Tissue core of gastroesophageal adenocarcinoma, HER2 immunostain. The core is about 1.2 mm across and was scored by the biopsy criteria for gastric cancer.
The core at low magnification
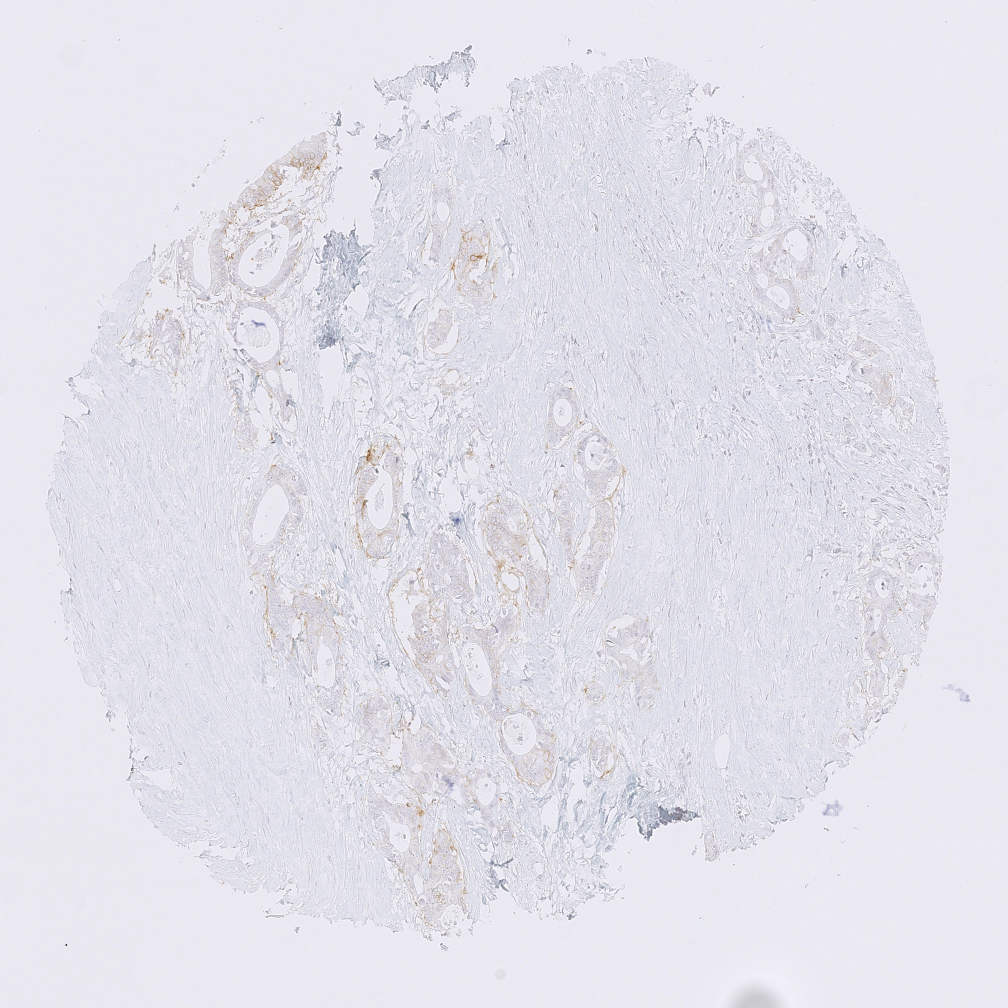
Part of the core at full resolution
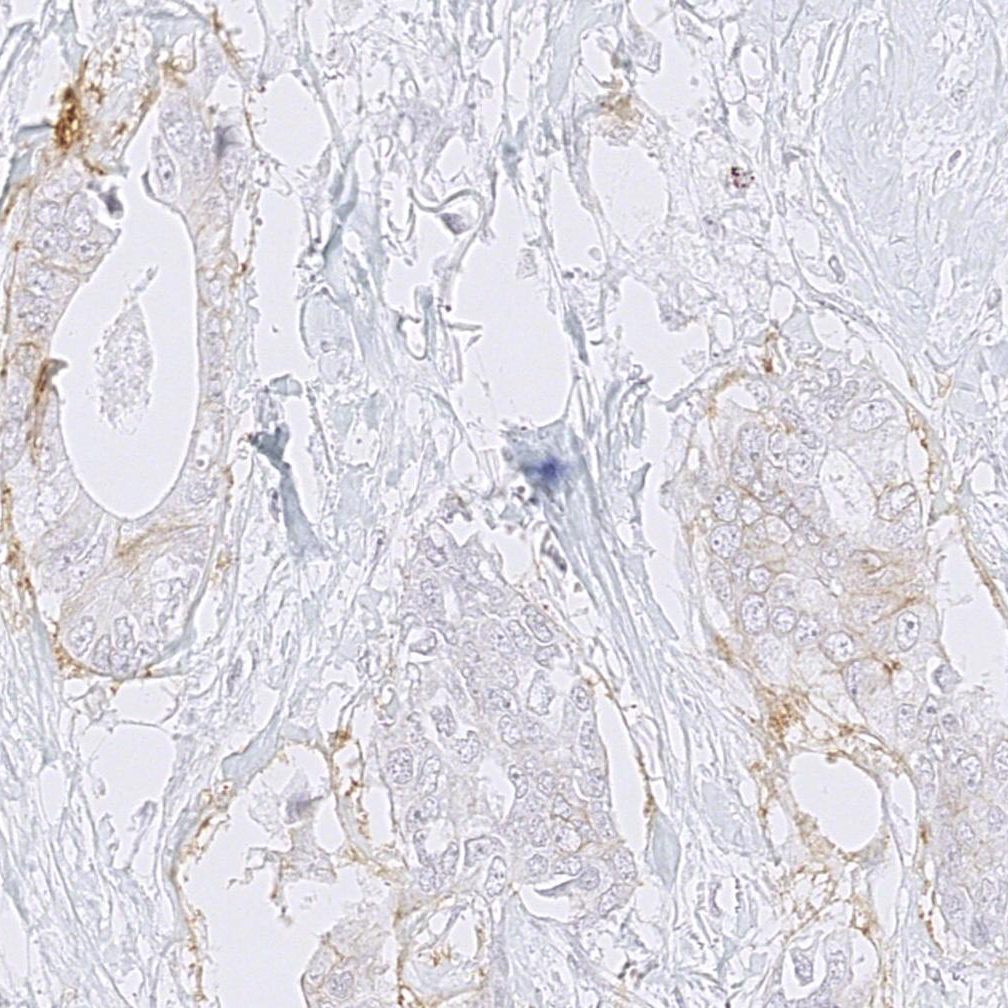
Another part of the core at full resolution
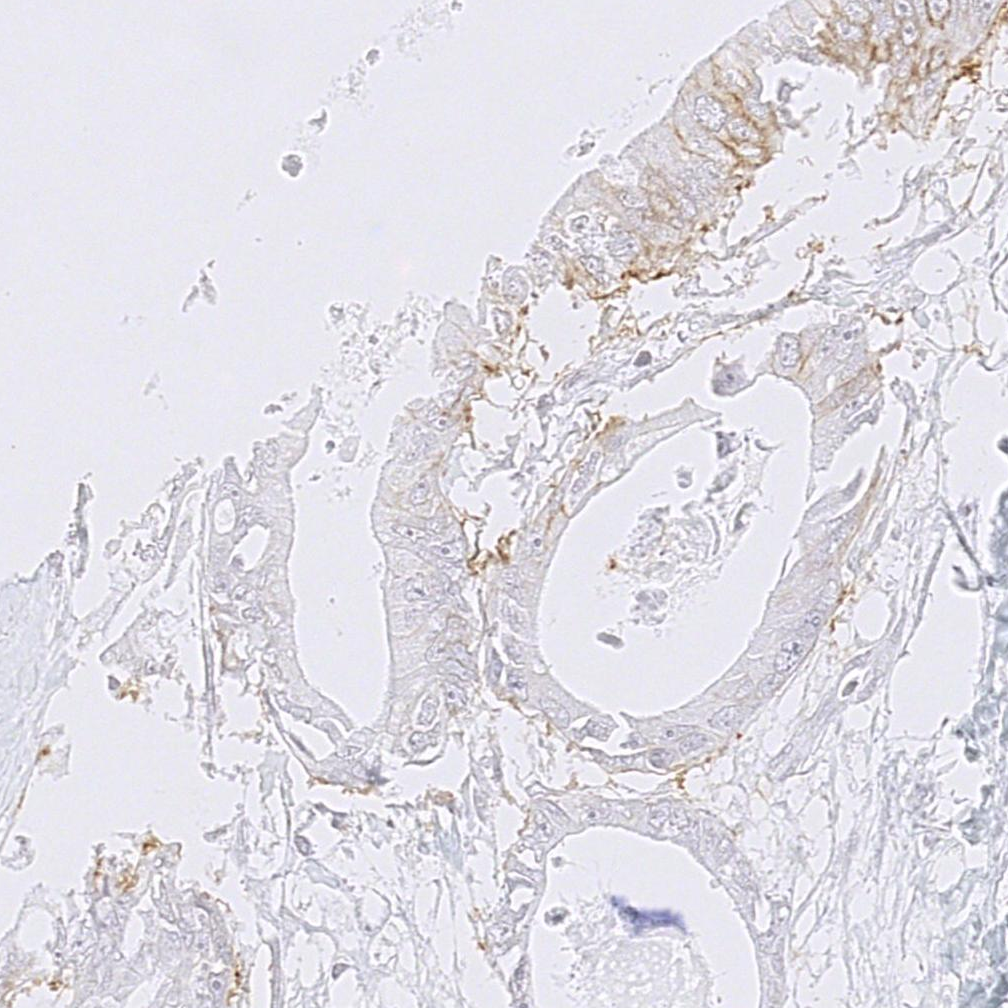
HER2 score: 1+
Interpretation: negative